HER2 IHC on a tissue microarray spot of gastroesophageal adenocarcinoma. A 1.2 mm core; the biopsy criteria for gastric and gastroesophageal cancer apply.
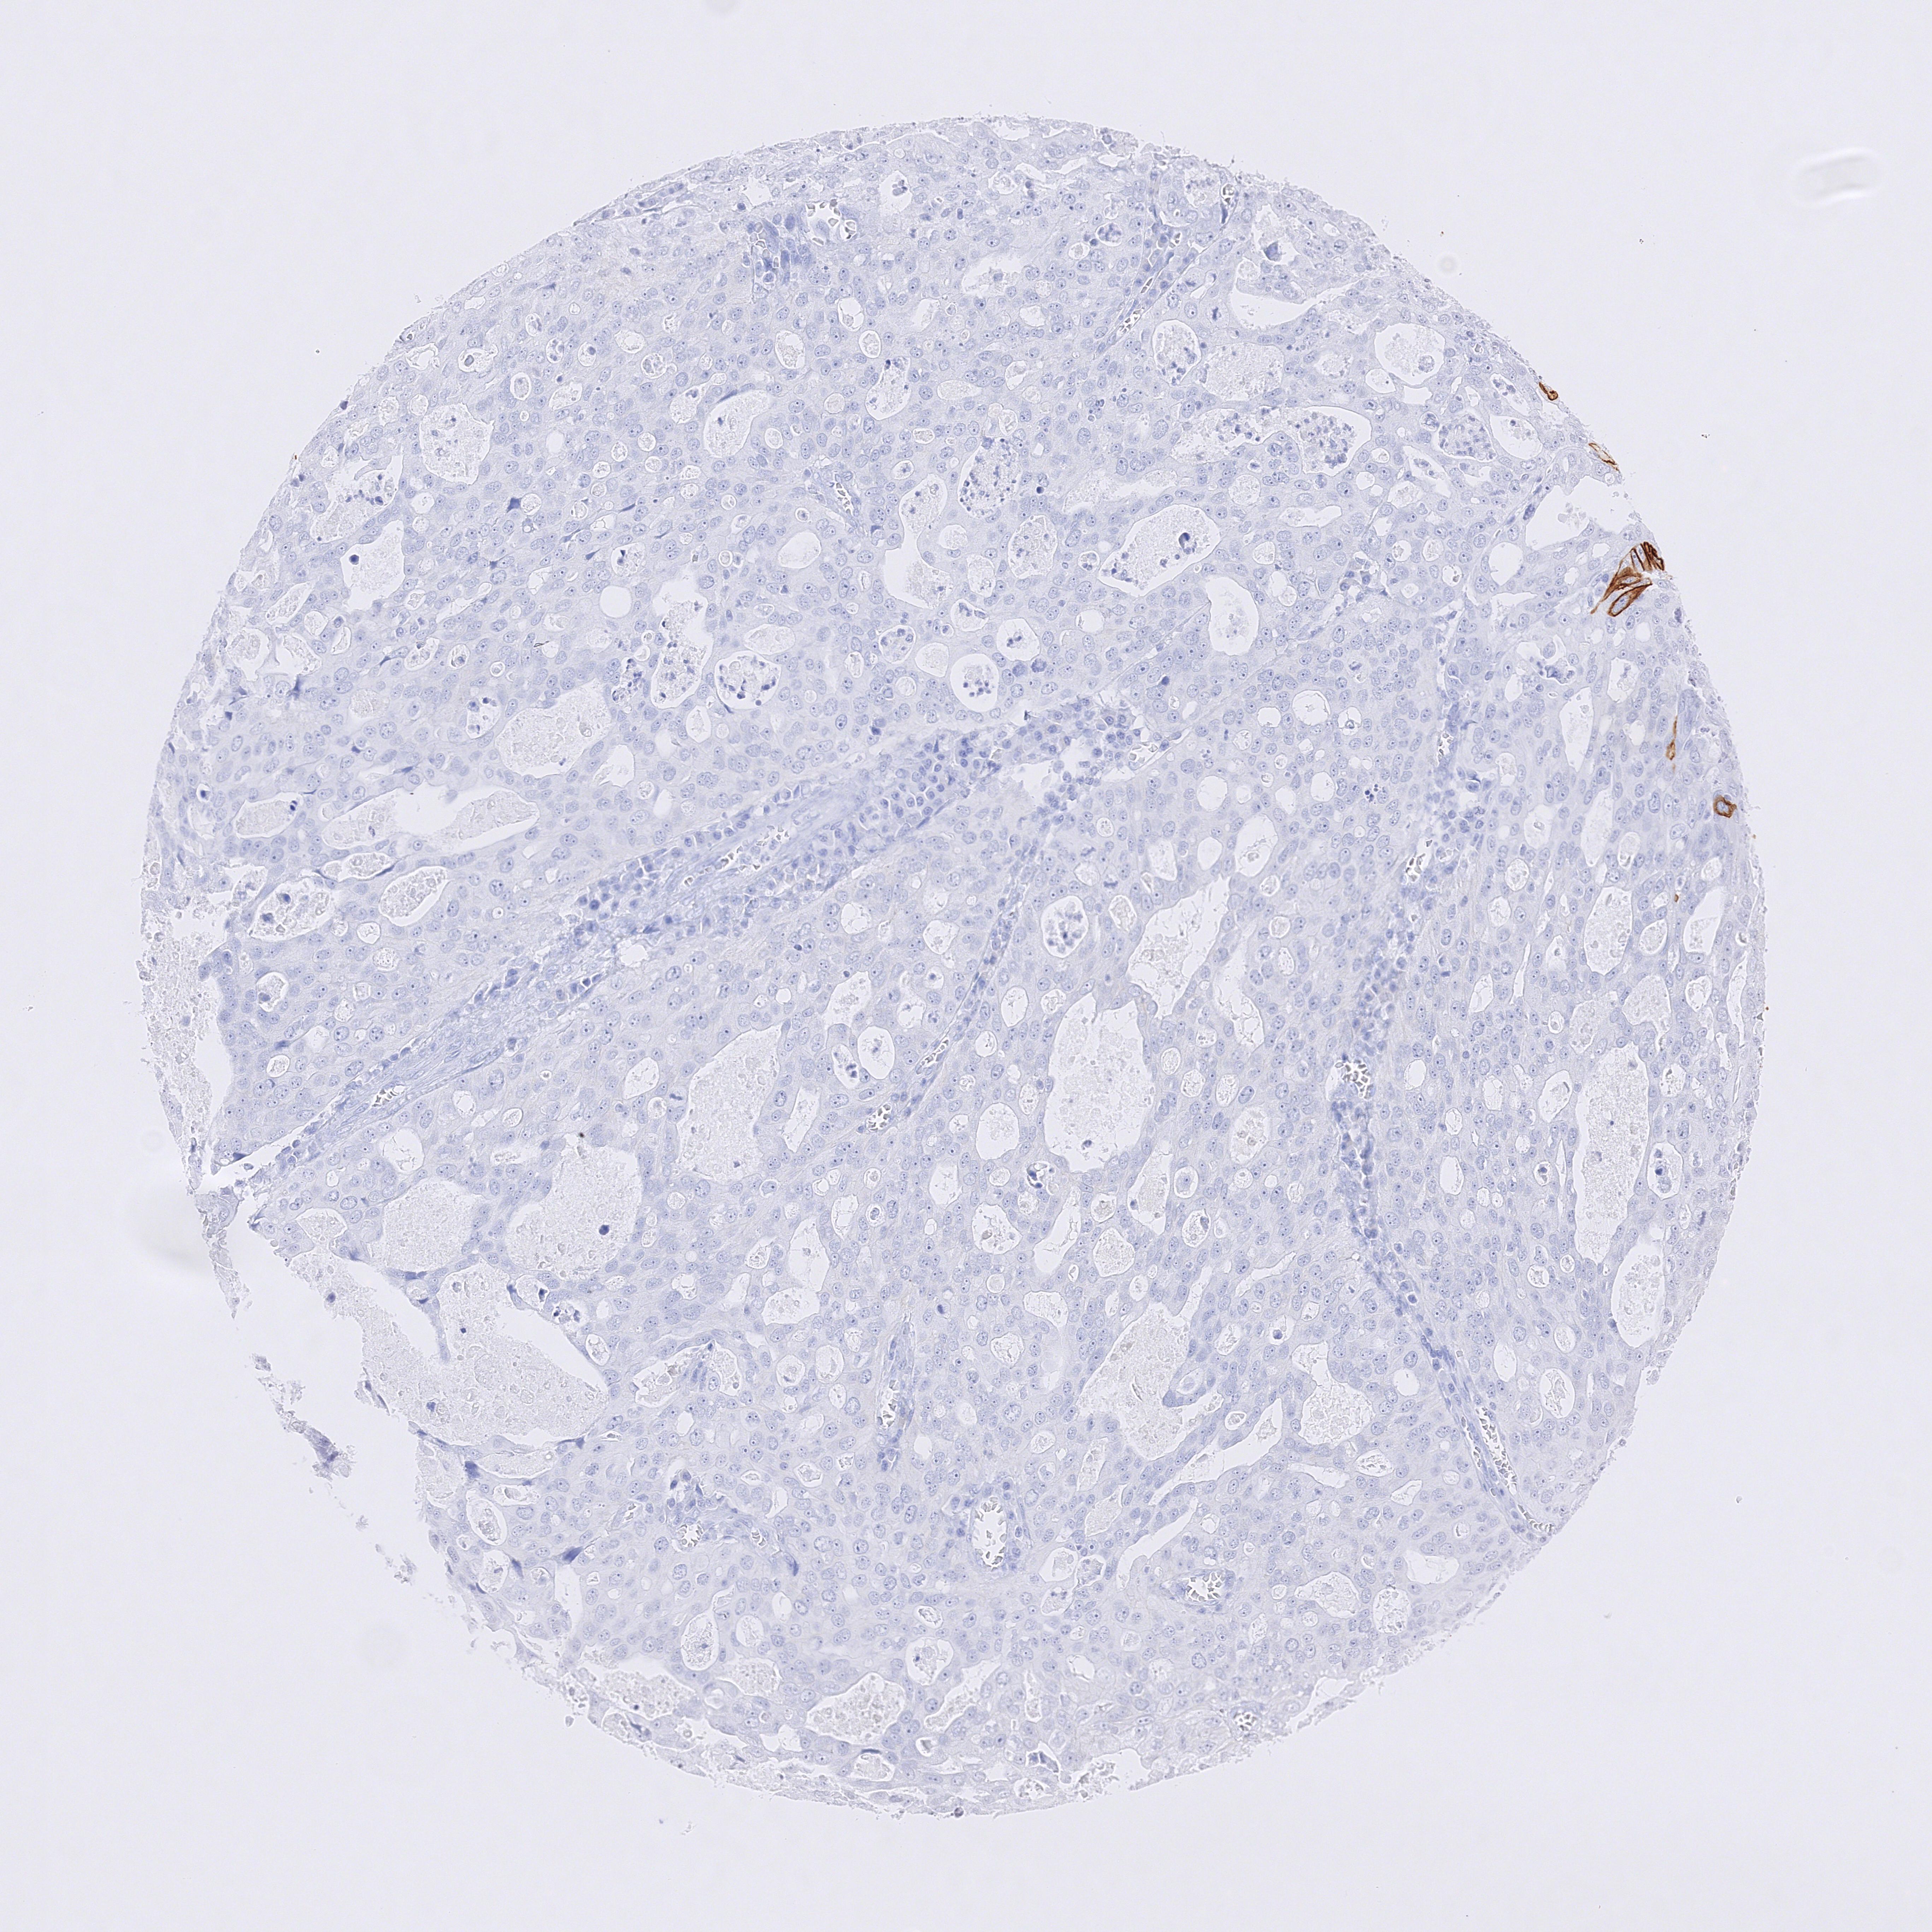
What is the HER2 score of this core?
IHC score: 0 (negative).